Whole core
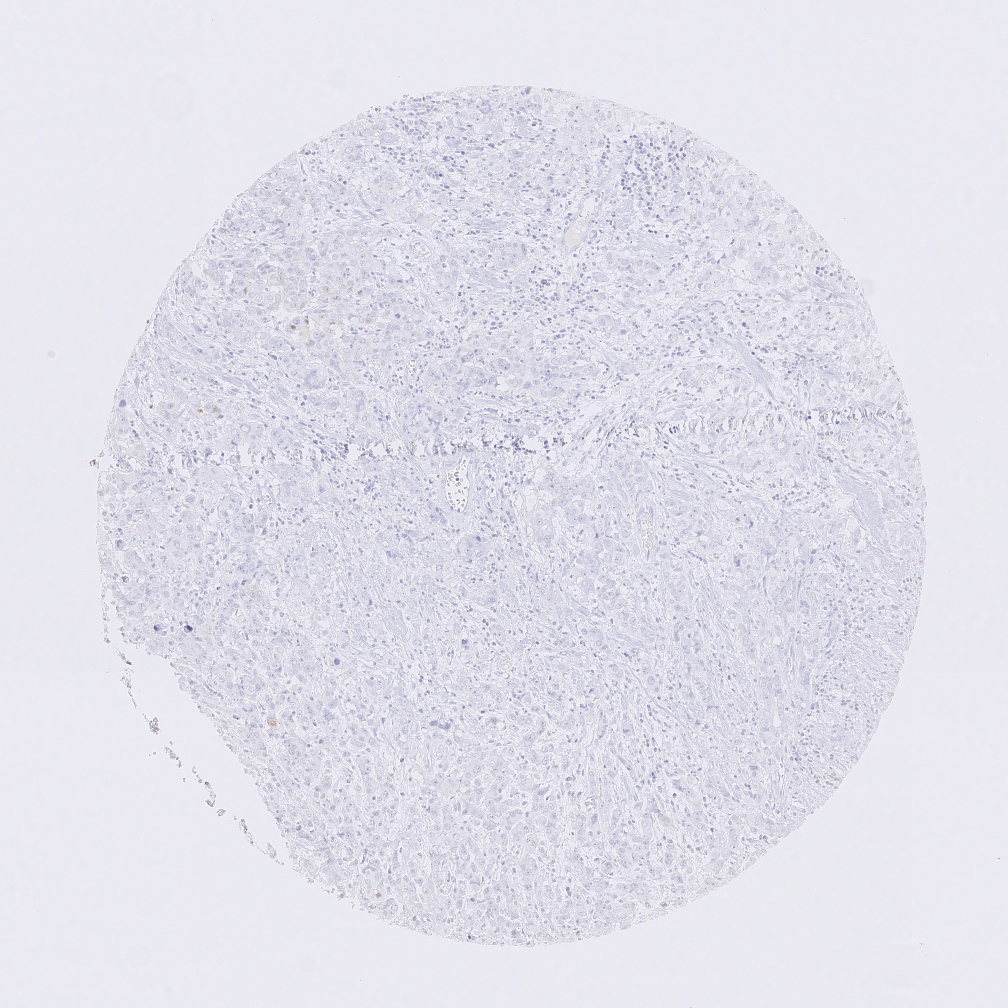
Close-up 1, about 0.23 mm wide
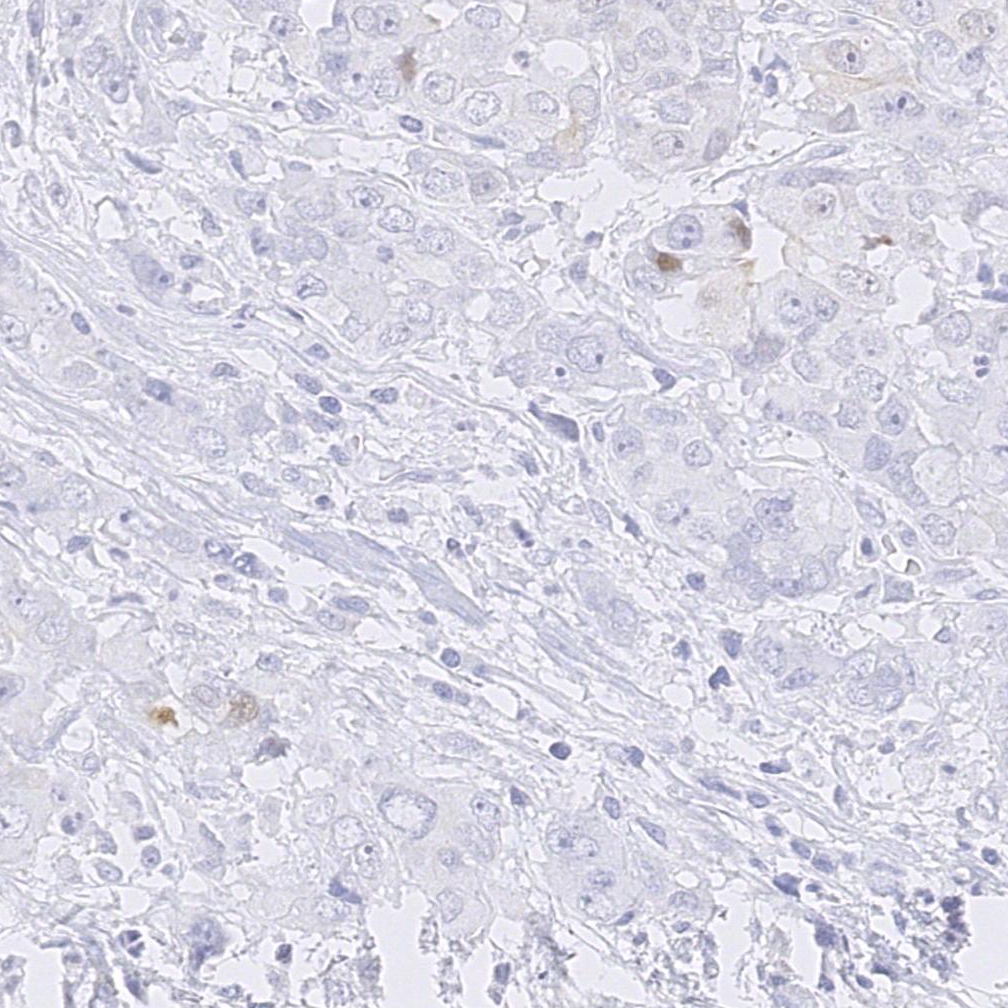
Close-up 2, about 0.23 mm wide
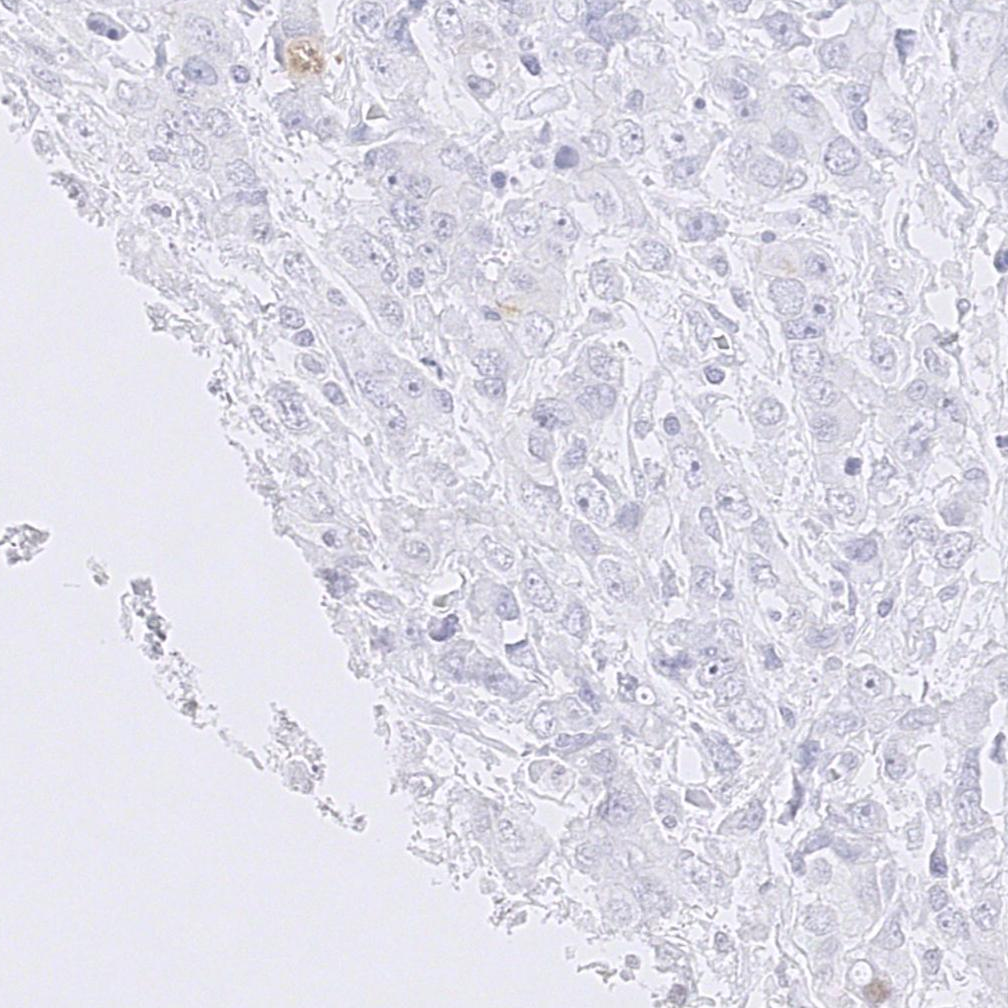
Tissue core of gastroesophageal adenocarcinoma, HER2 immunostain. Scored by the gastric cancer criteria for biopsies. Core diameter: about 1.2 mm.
HER2 score: 0
Interpretation: negative